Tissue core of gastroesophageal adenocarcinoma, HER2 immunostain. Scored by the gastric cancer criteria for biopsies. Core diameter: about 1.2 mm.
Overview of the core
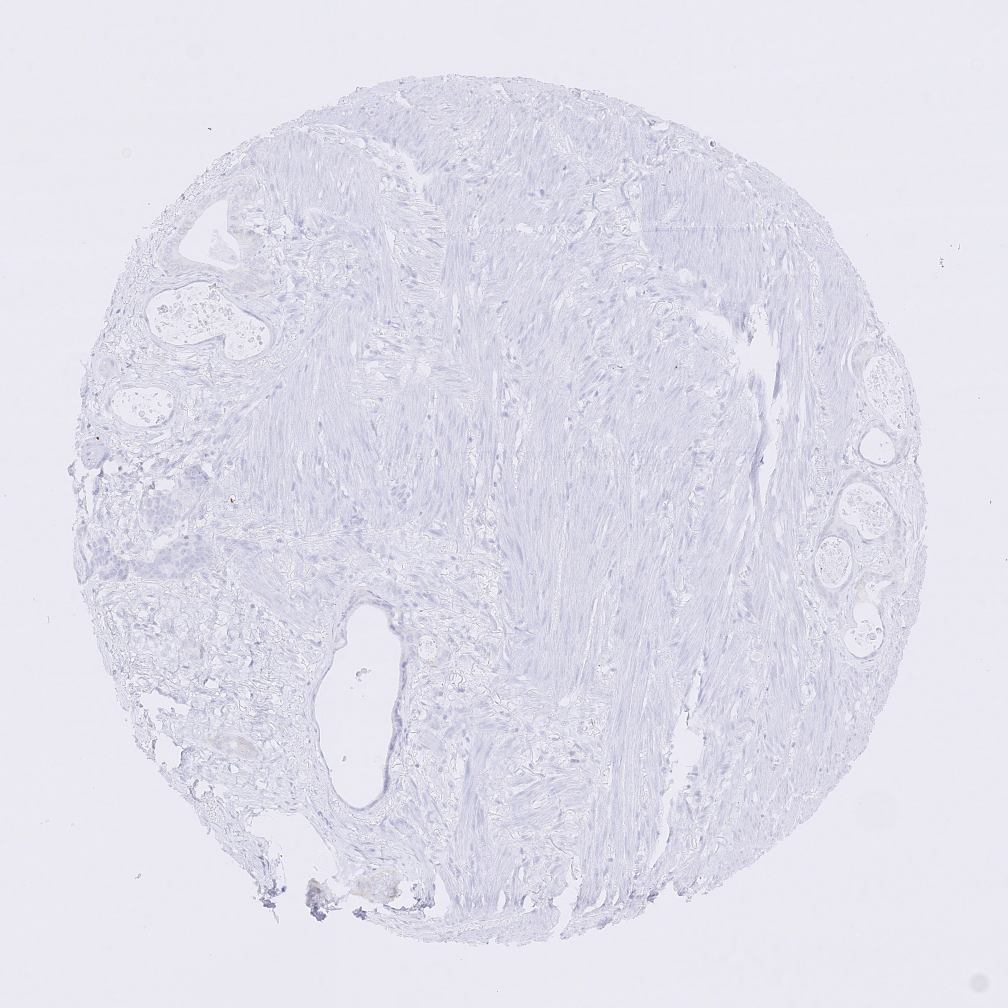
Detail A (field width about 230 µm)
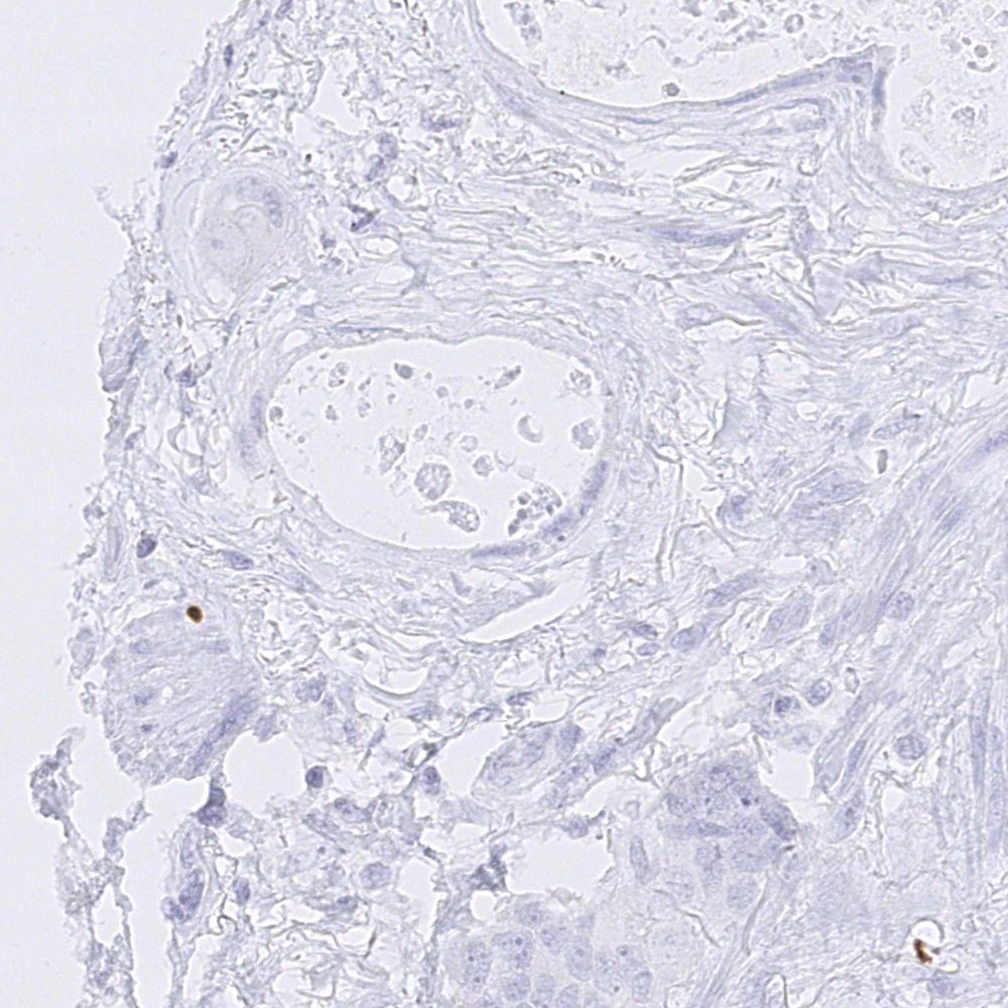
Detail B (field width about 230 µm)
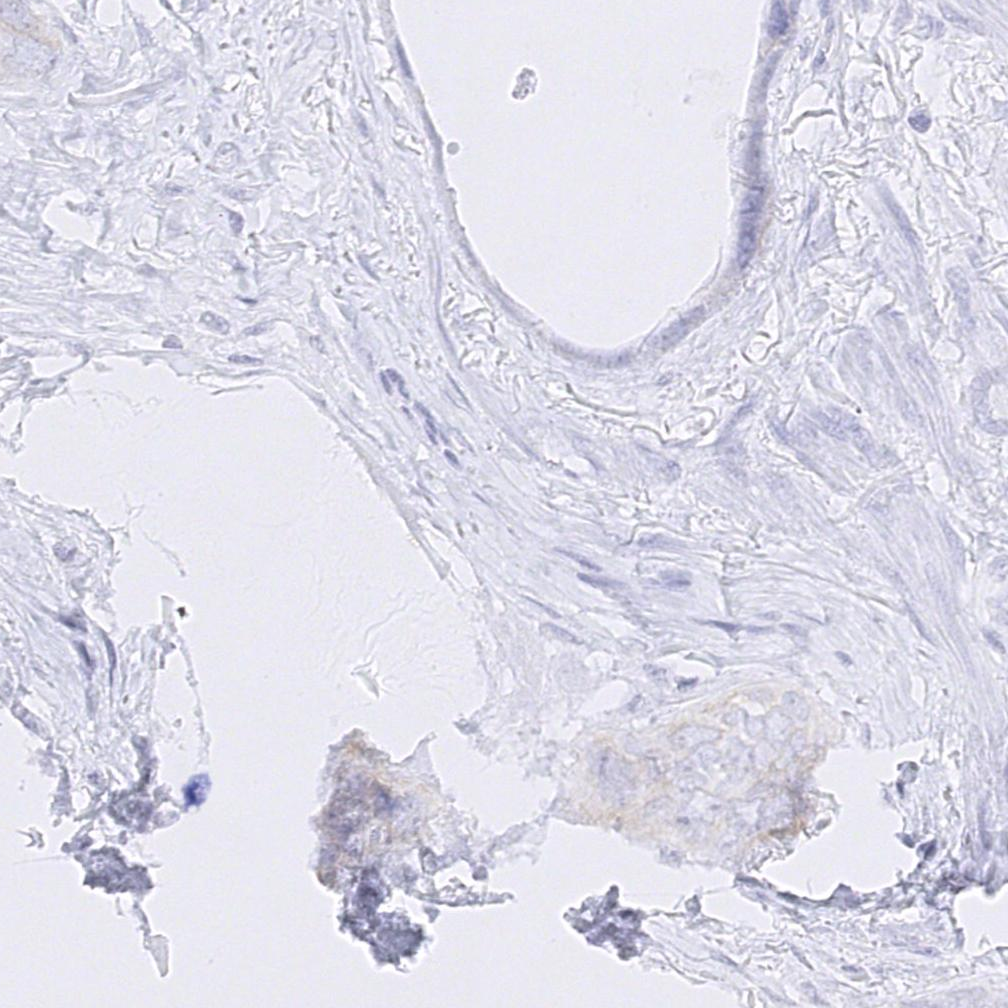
HER2 IHC score: 0
Interpretation: negative